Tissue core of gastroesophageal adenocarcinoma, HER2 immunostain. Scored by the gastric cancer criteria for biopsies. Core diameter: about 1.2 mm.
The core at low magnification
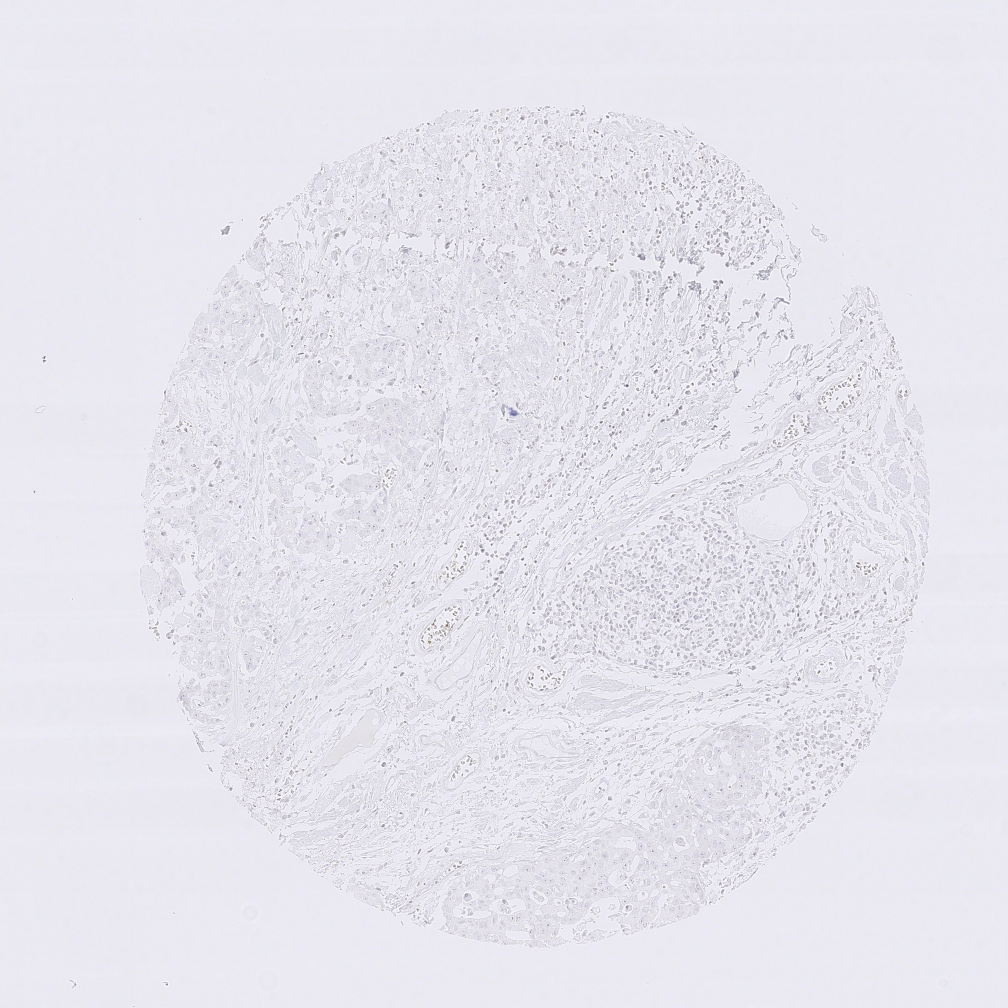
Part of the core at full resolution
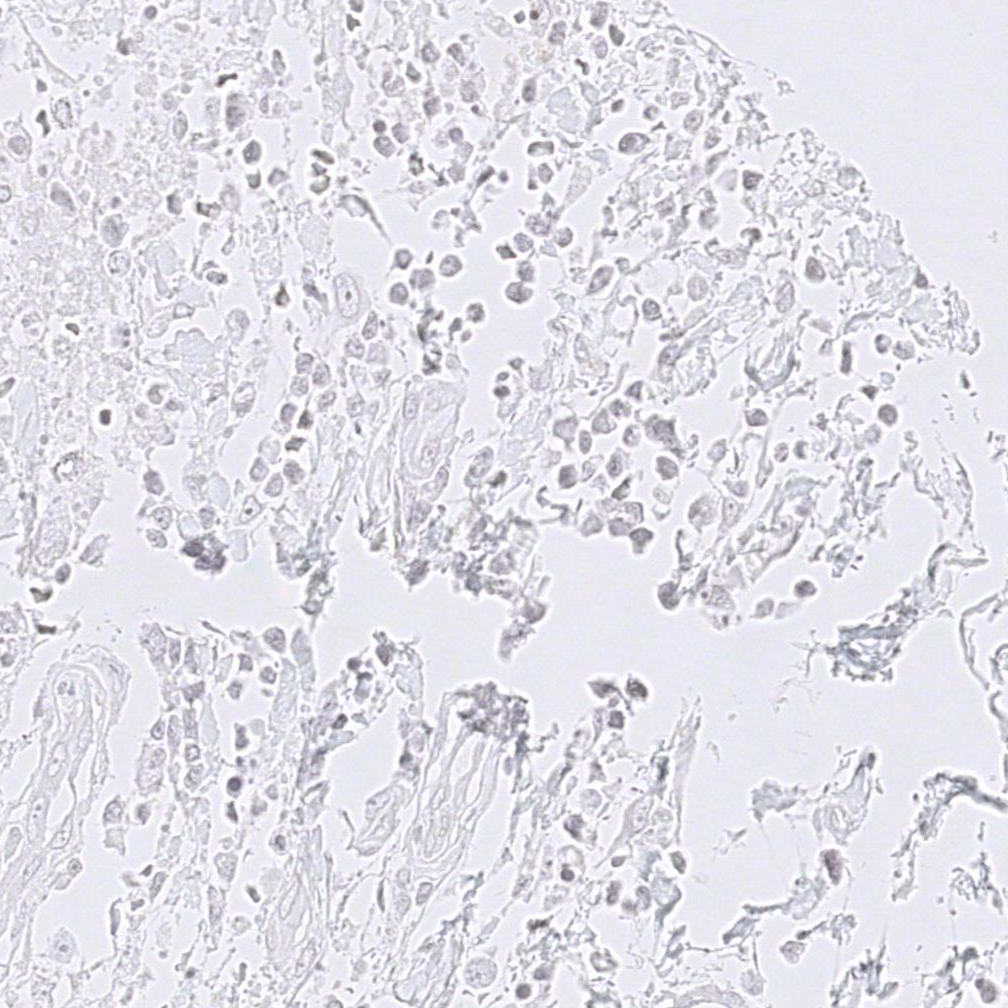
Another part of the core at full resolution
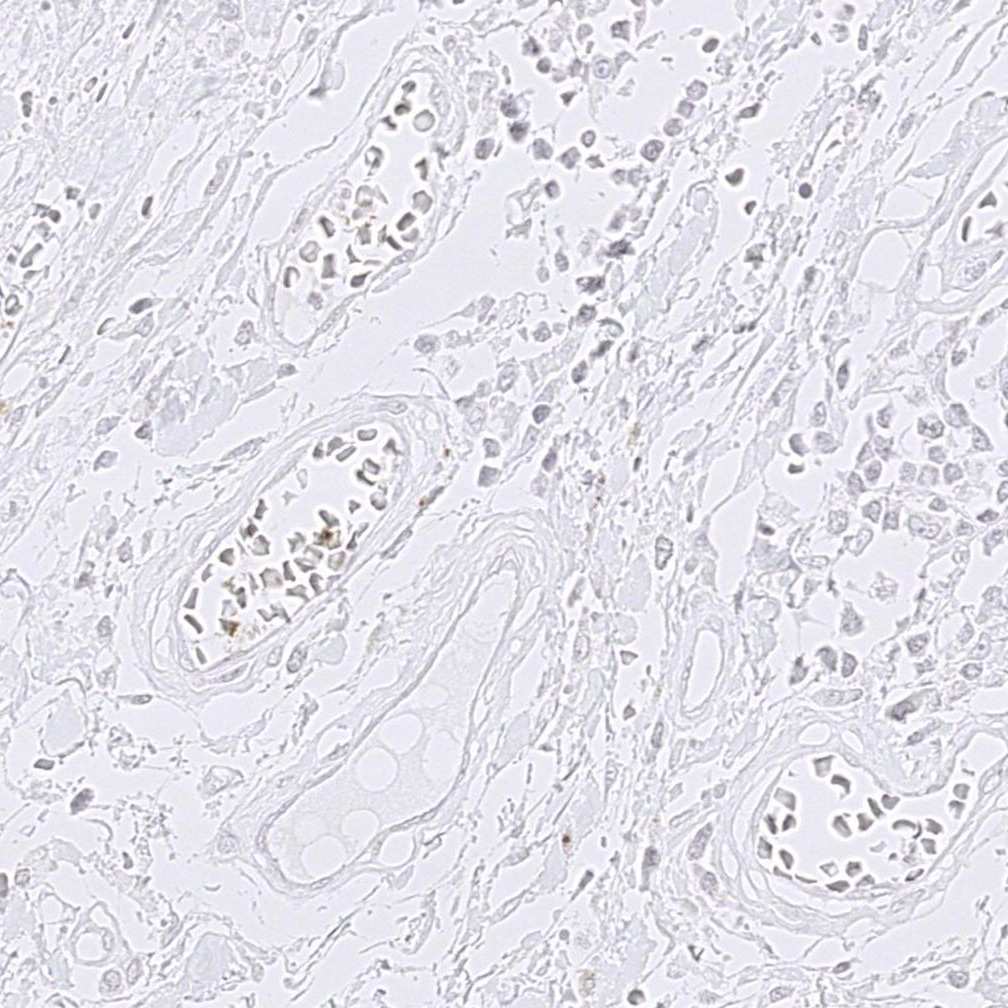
HER2 score 0, negative.